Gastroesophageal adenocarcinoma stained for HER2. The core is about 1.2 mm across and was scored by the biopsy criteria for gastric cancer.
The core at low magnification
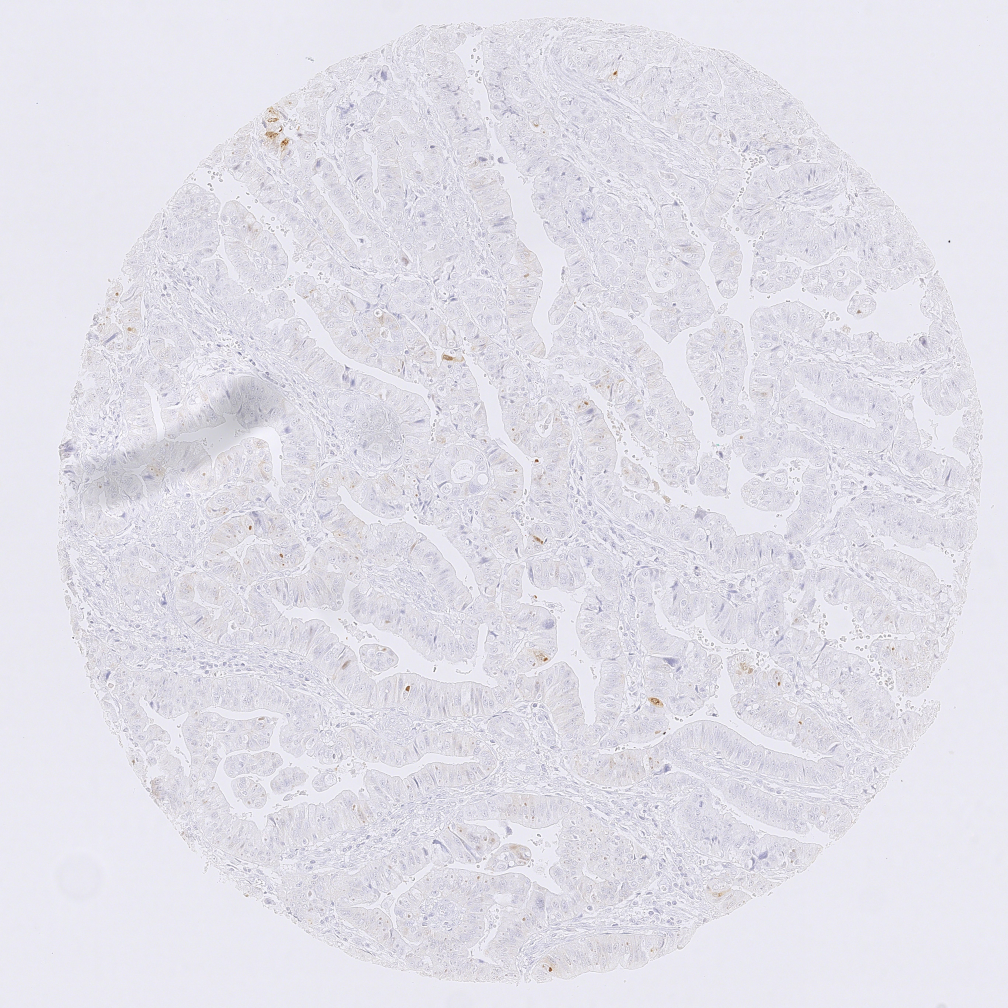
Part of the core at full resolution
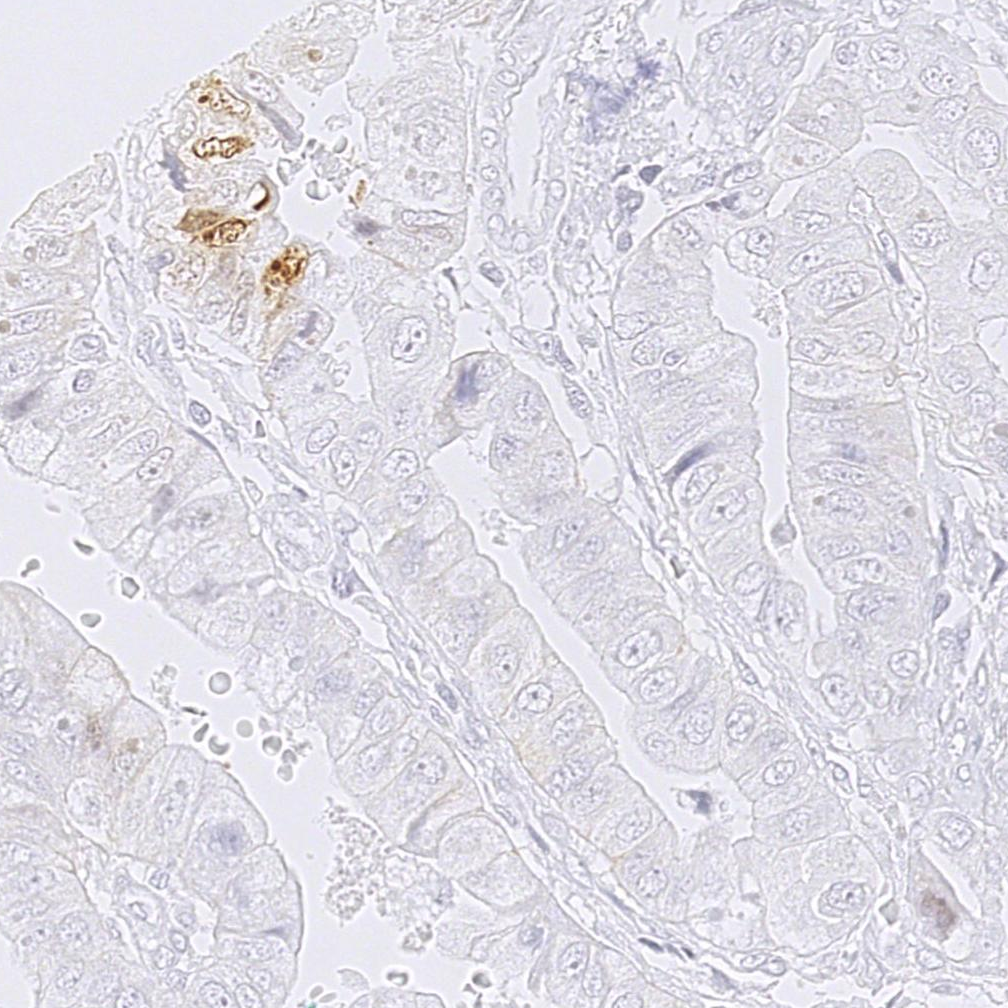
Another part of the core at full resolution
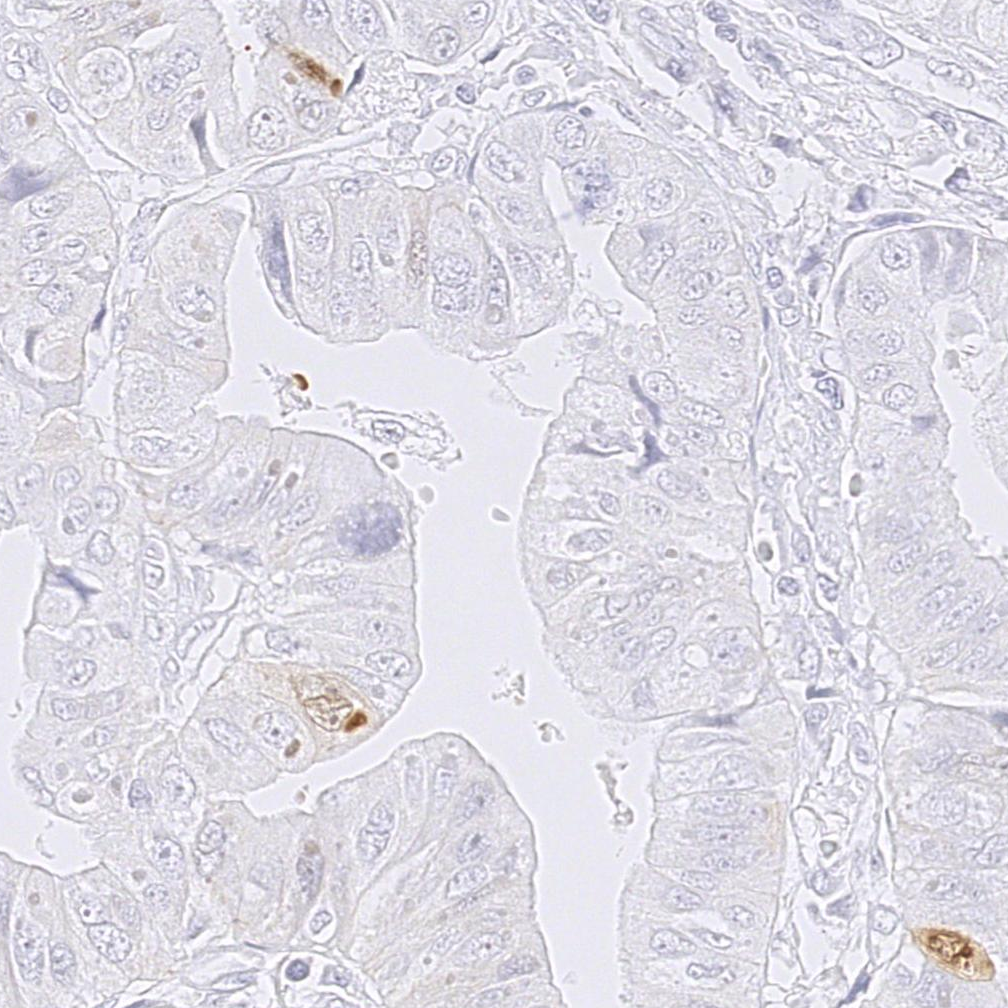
Score 0, which is negative.